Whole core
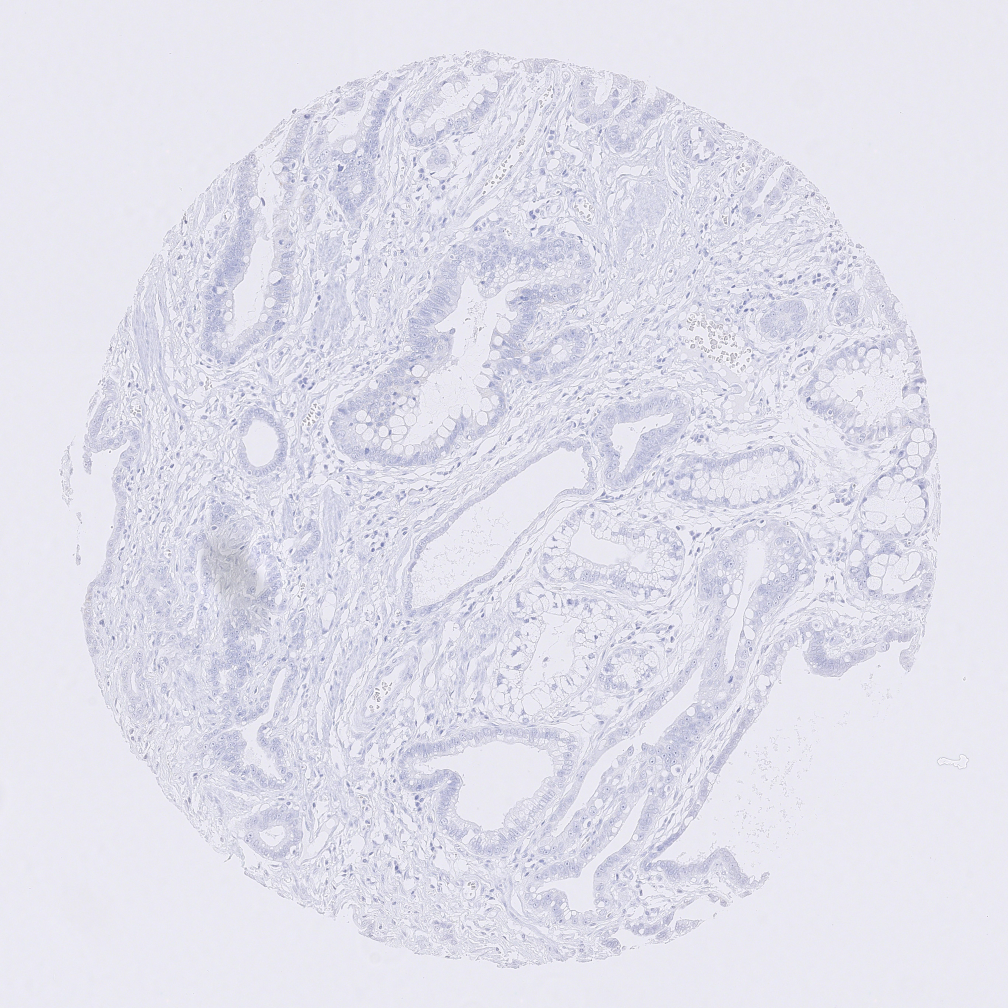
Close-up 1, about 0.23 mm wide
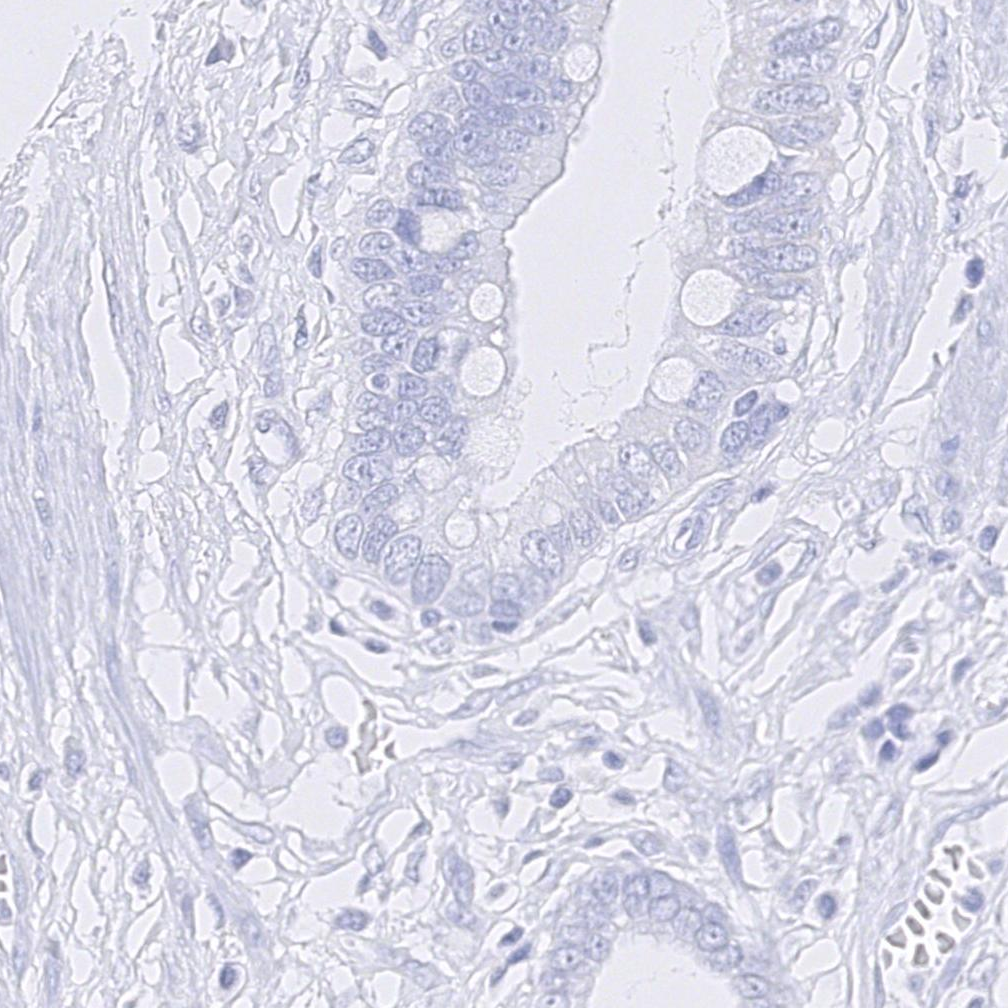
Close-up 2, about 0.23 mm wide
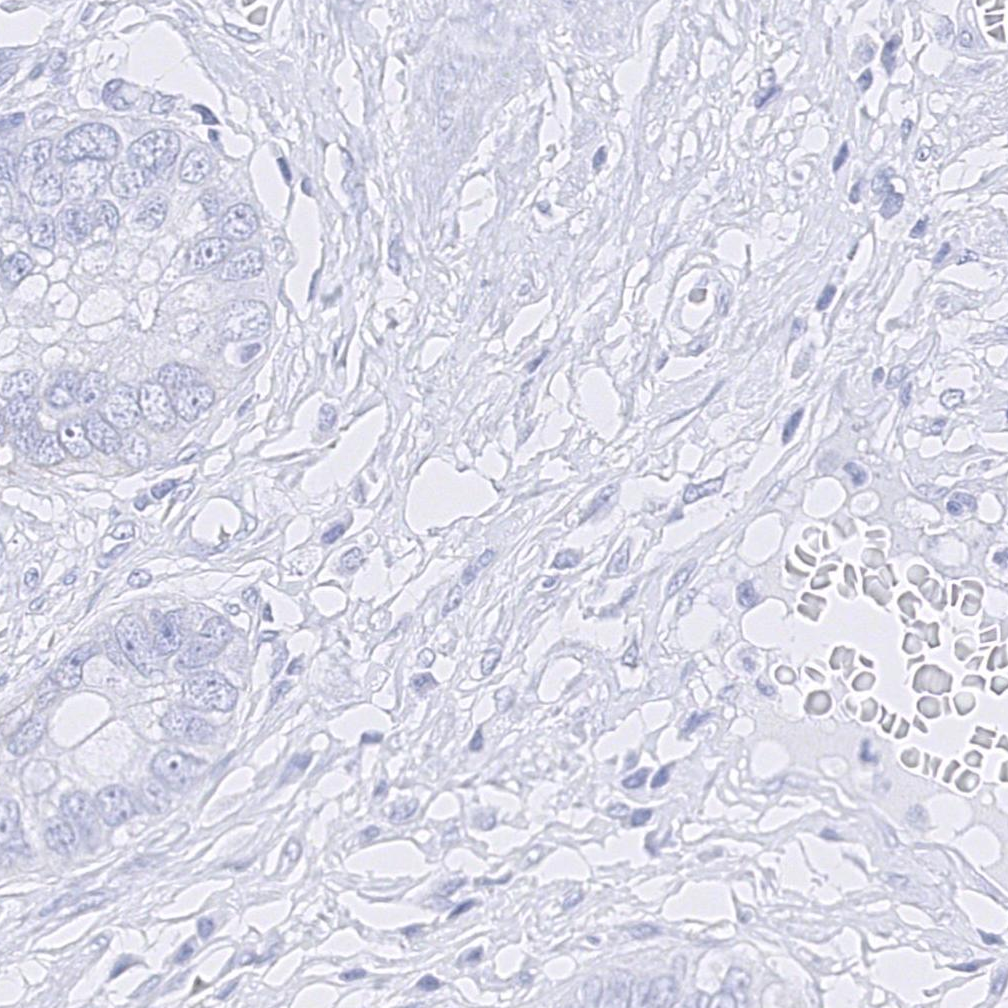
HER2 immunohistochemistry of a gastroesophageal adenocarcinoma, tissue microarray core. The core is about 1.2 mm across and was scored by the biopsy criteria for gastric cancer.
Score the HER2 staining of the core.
HER2 IHC score: 0 (negative).